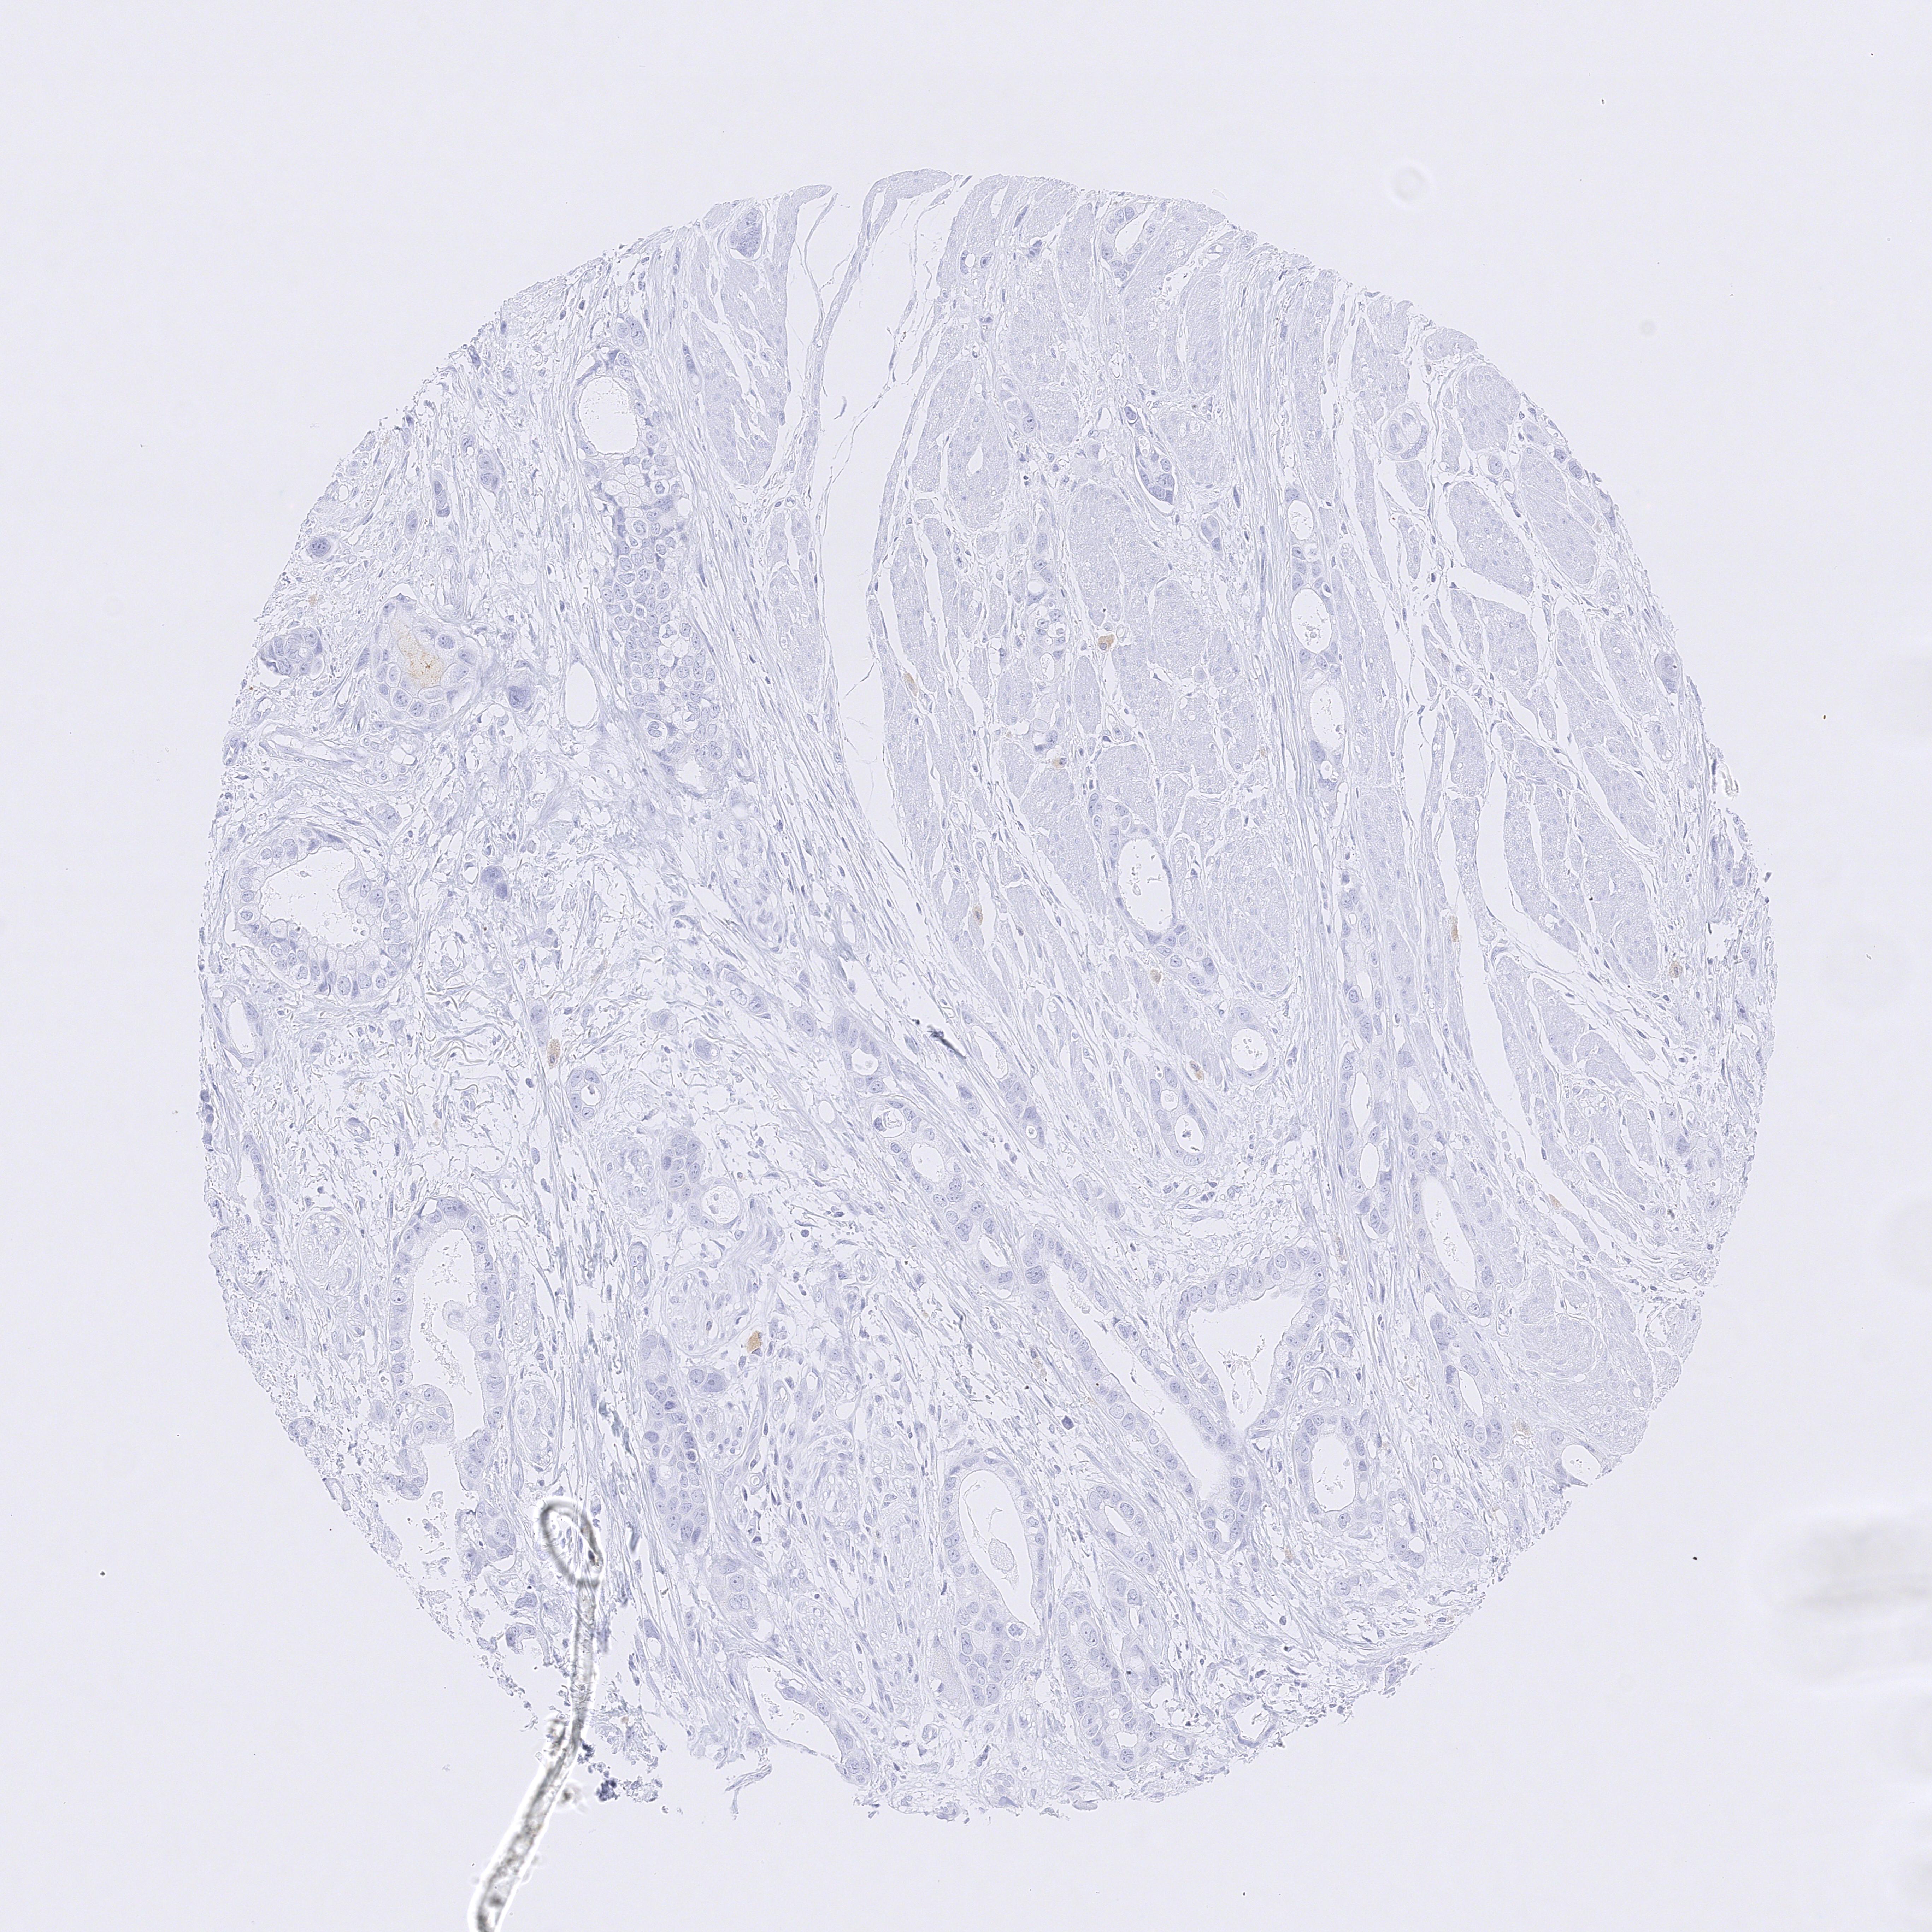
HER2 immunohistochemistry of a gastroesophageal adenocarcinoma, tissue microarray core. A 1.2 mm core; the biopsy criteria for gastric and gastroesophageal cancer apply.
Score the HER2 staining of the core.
Negative for HER2 by immunohistochemistry (score 0).